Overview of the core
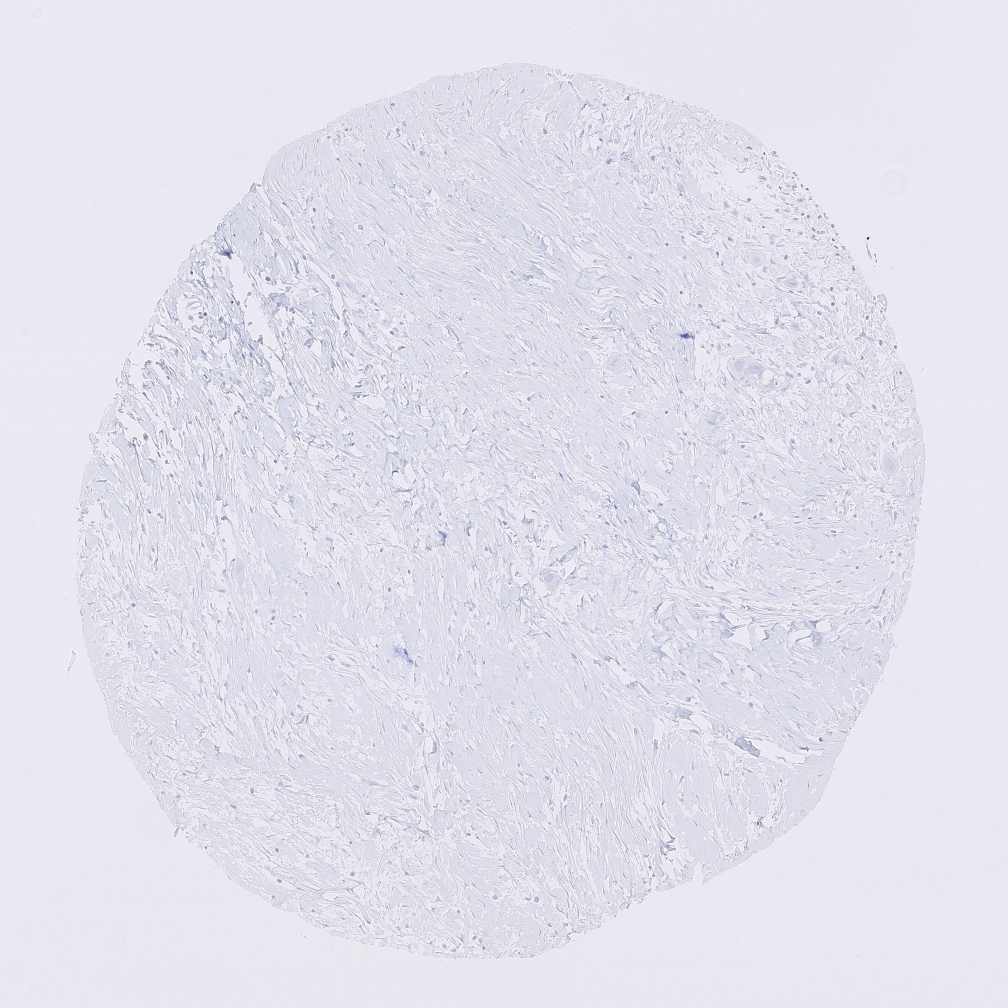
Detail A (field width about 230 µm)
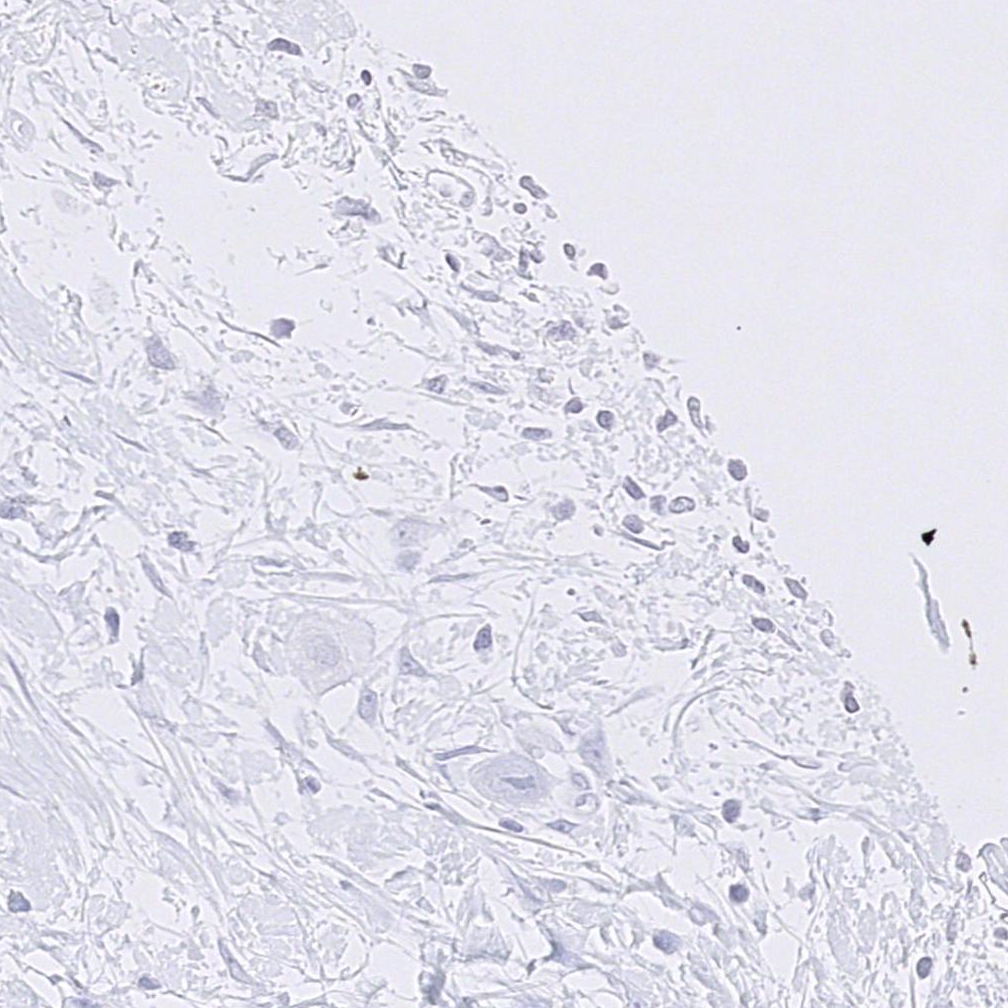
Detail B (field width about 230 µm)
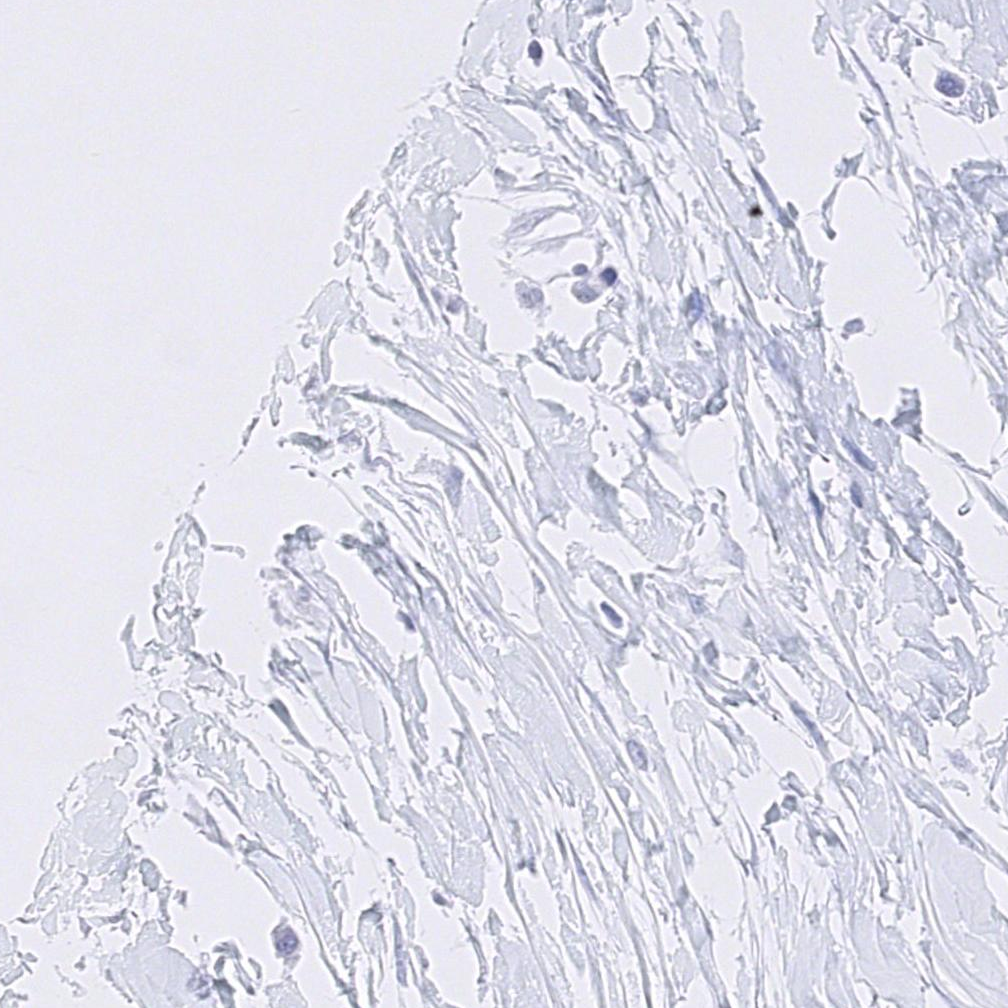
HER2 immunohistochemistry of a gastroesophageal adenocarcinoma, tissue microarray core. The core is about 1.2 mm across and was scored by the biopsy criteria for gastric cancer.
HER2 score: 0
Interpretation: negative